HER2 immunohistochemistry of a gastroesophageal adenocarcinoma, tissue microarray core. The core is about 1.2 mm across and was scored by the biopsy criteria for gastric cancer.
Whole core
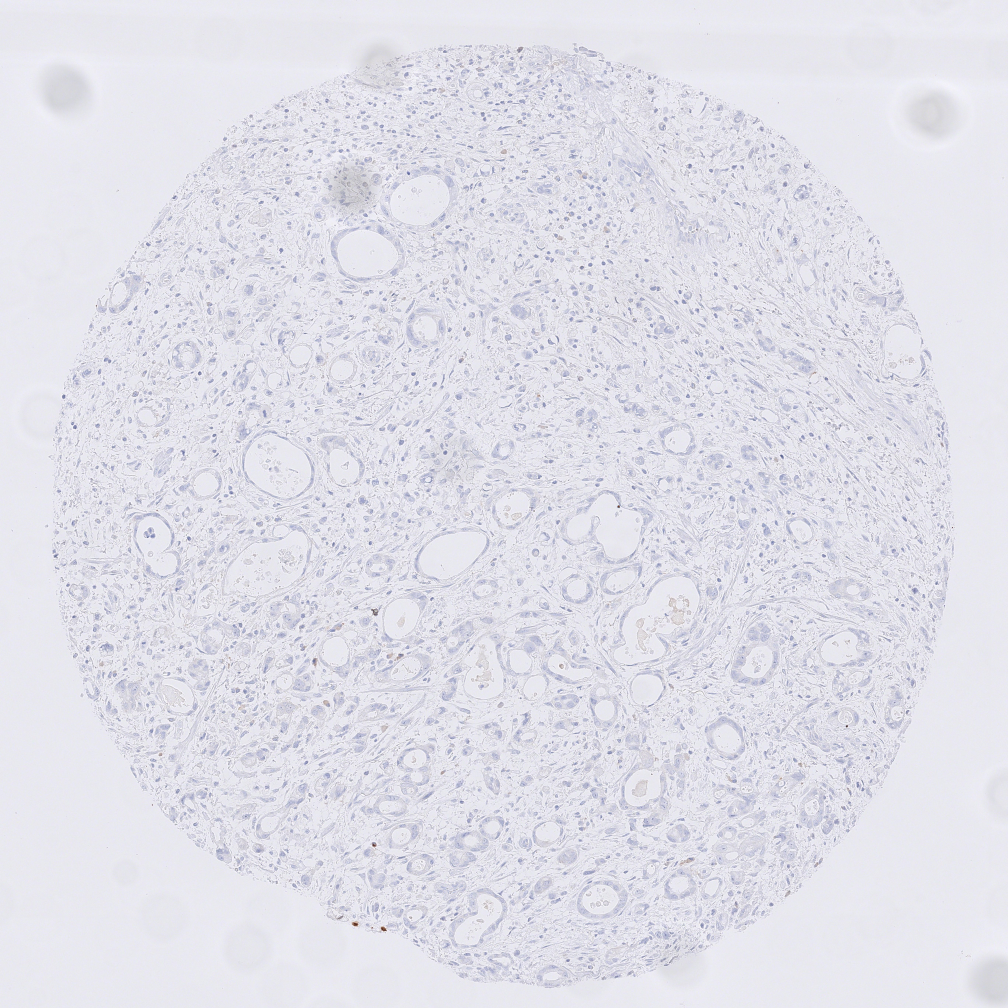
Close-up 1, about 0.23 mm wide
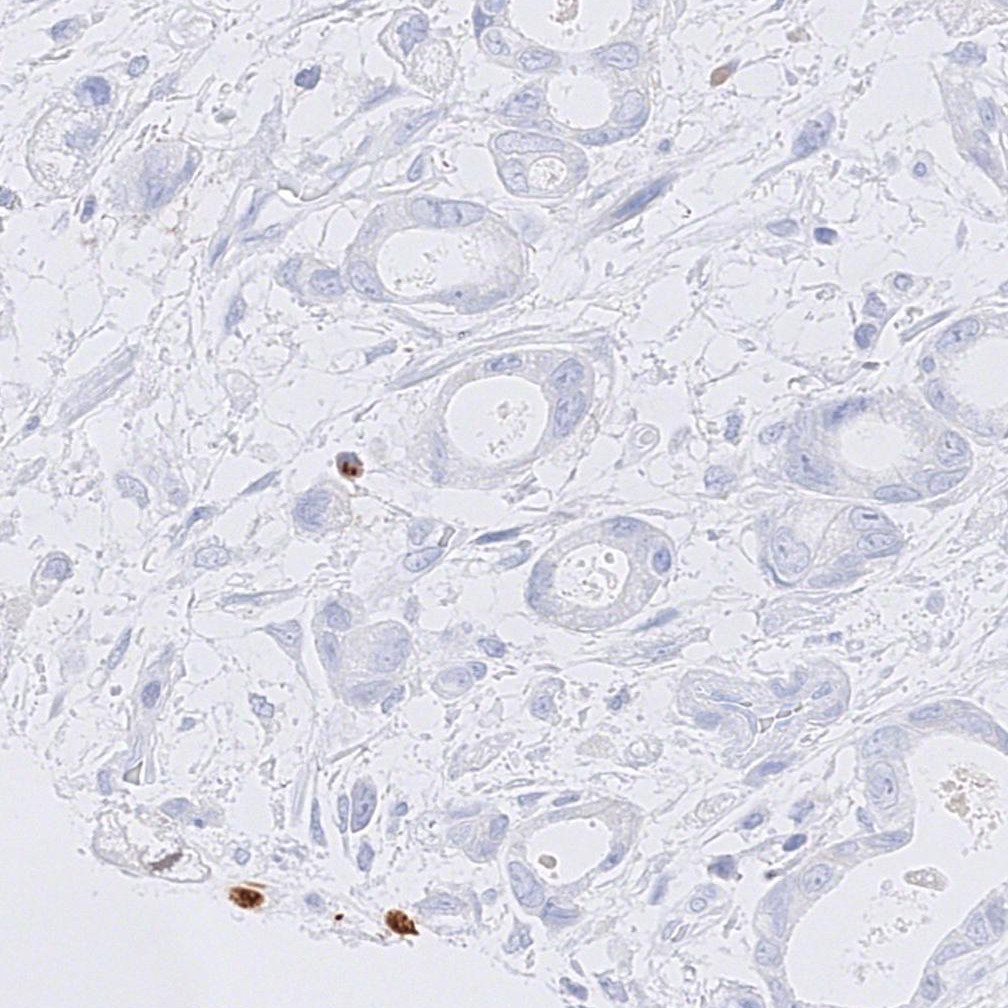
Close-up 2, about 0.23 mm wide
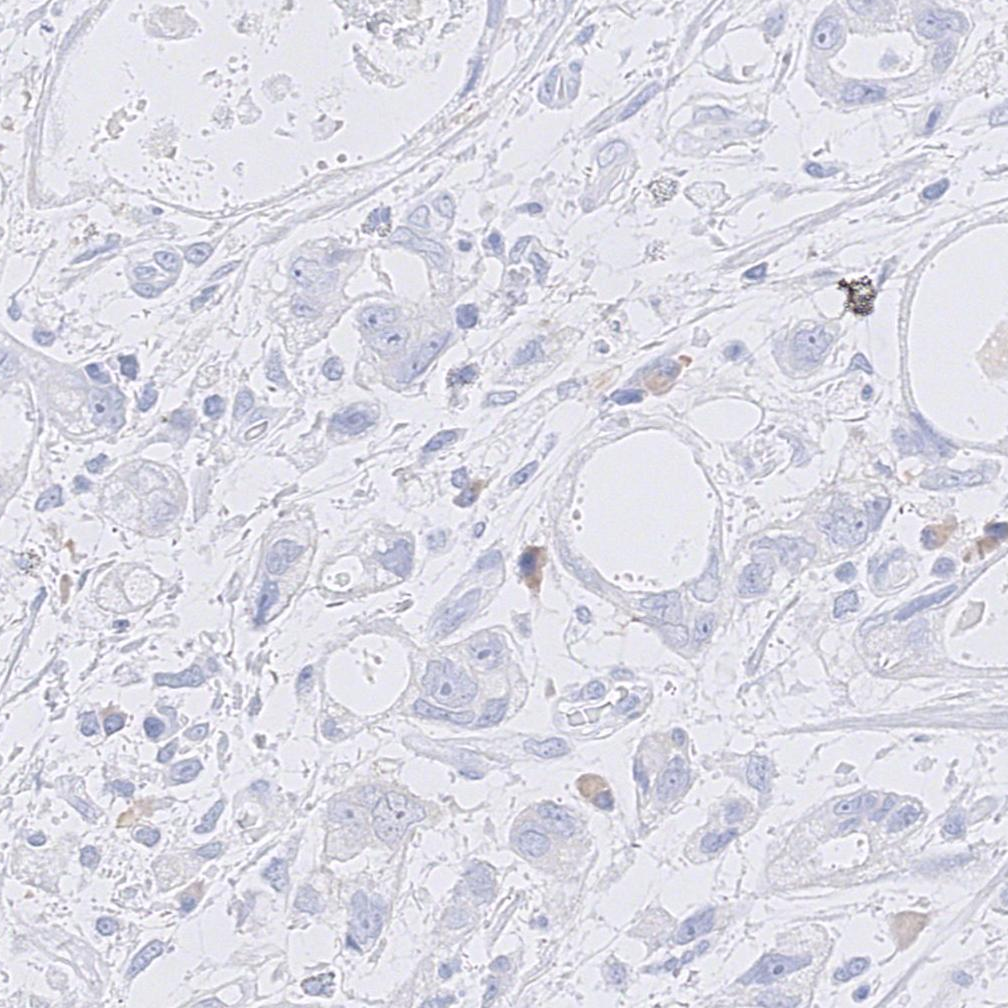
HER2 status: negative.